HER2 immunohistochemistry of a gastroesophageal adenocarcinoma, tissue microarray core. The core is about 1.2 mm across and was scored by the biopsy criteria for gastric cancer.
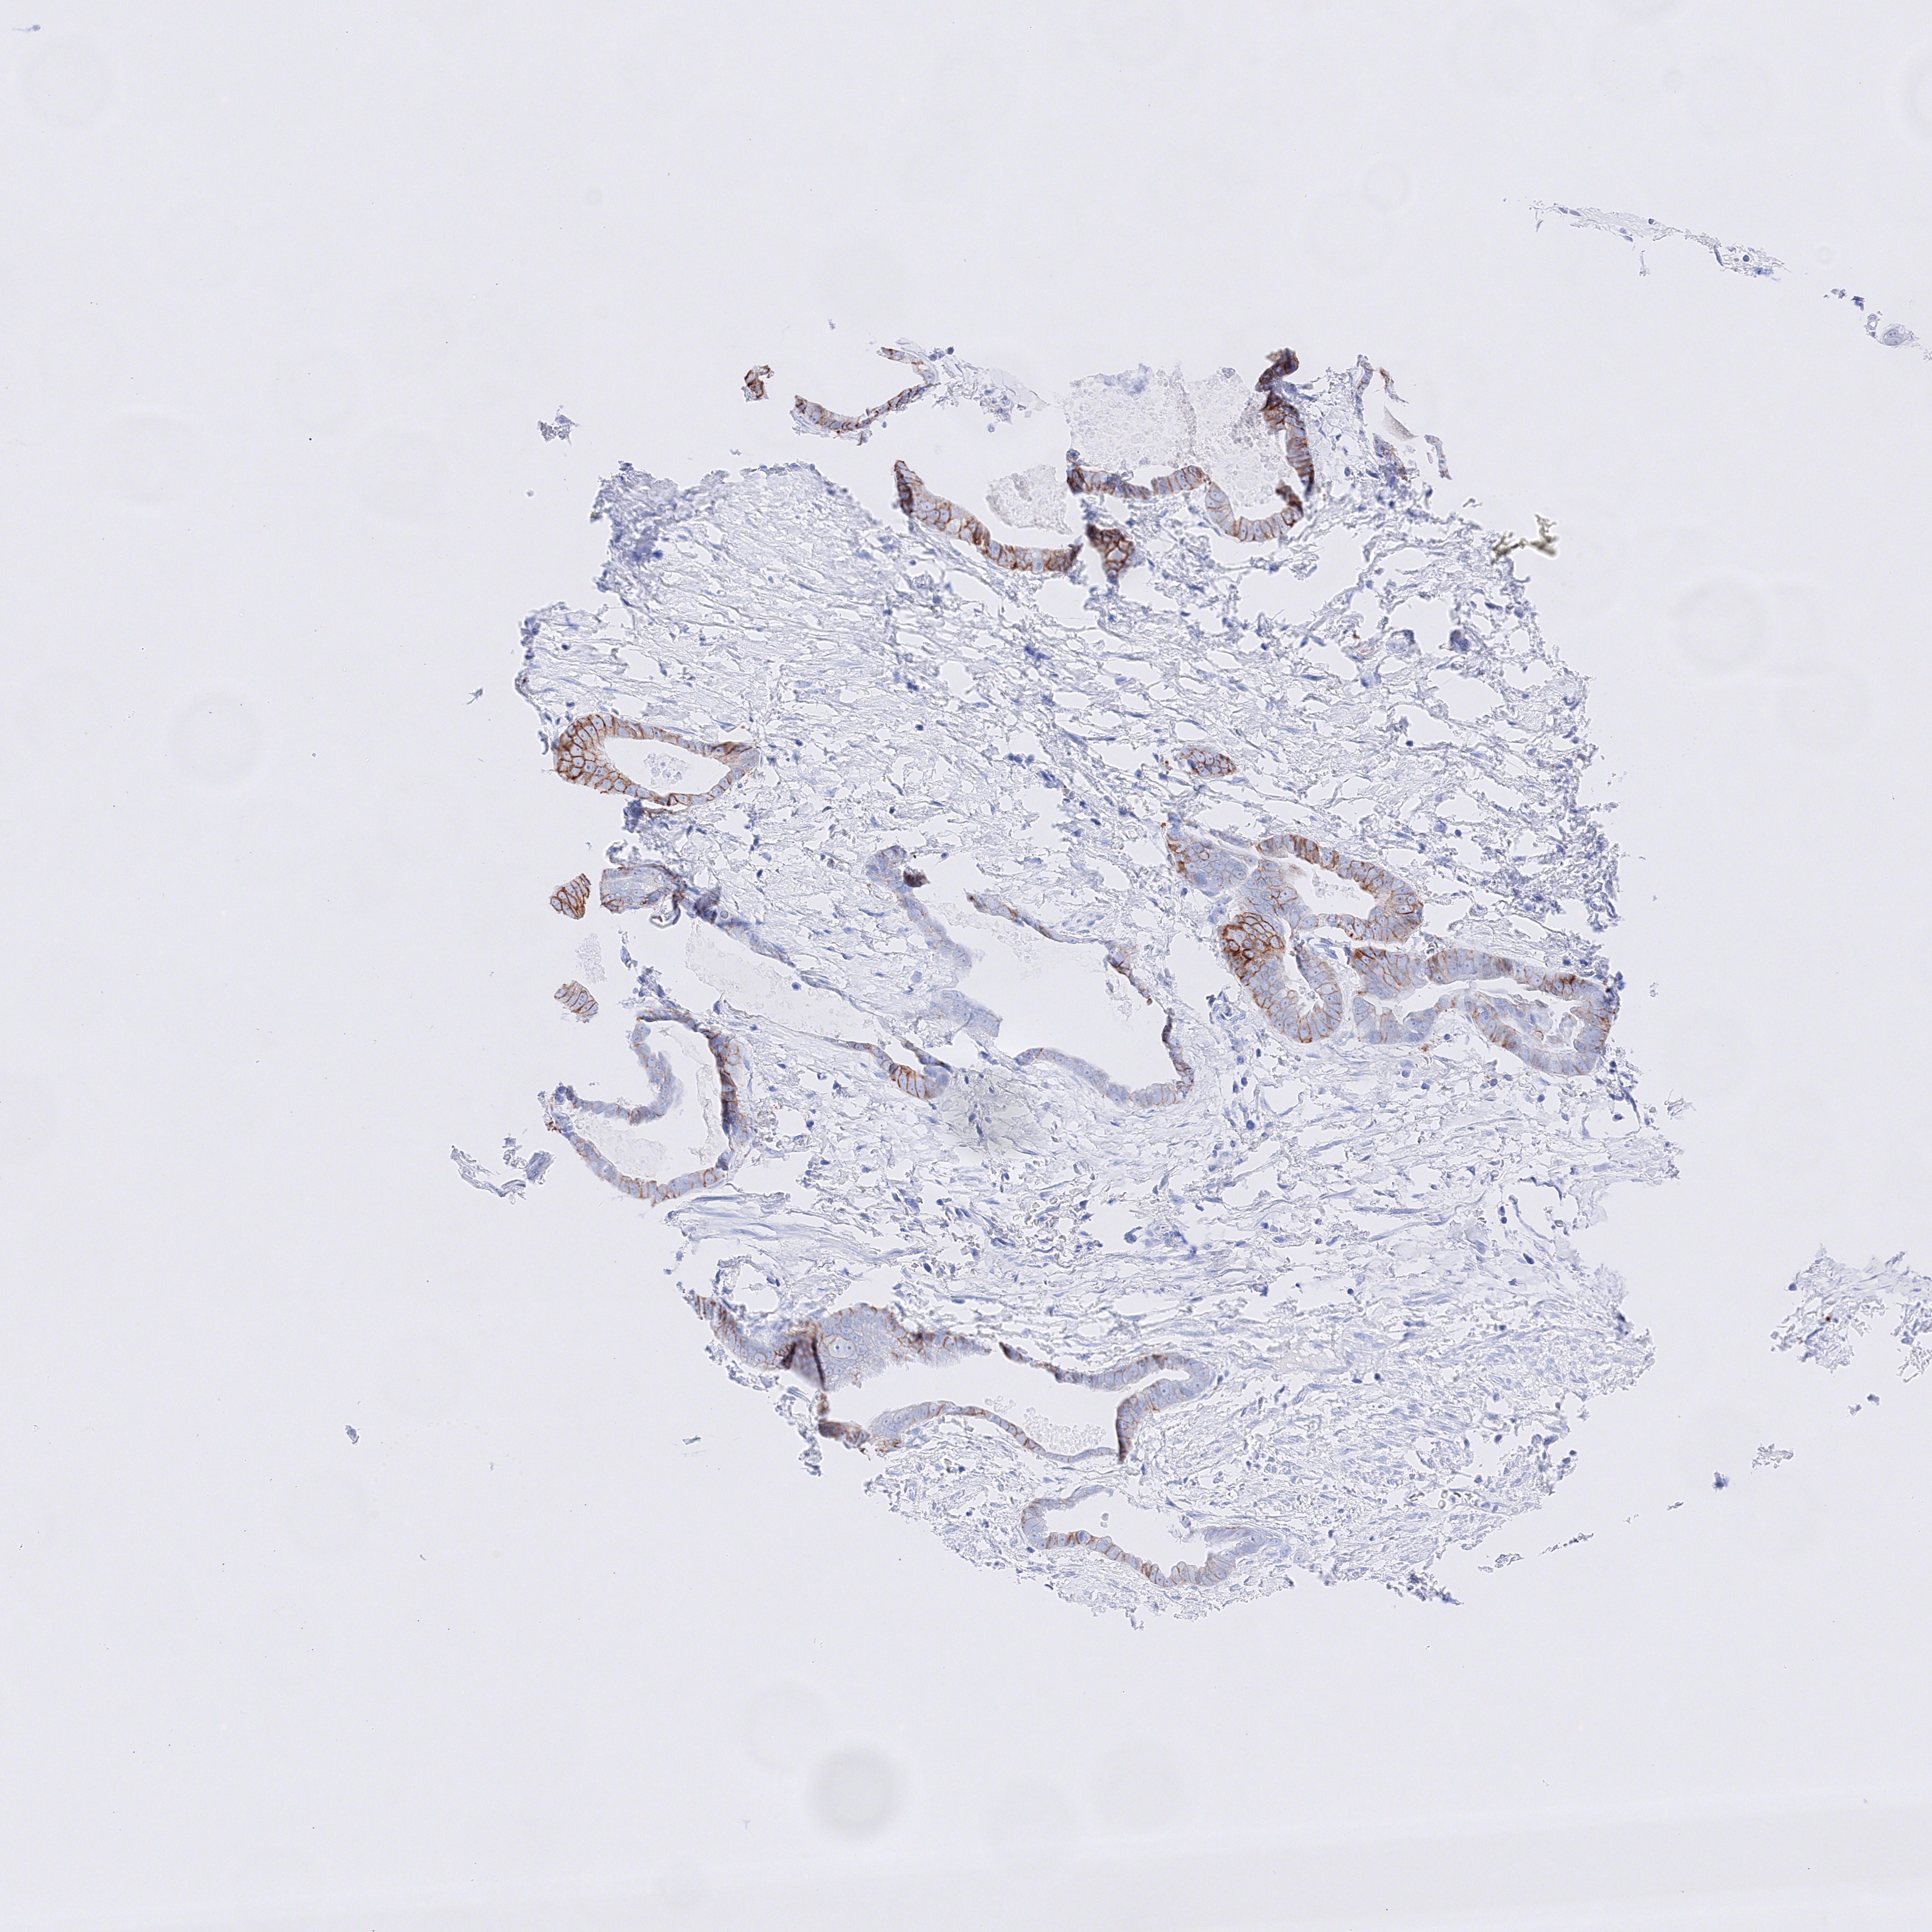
HER2 score 3+, defined as strong complete, basolateral or lateral membrane staining in a group of at least 5 tumor cells. The result is positive.